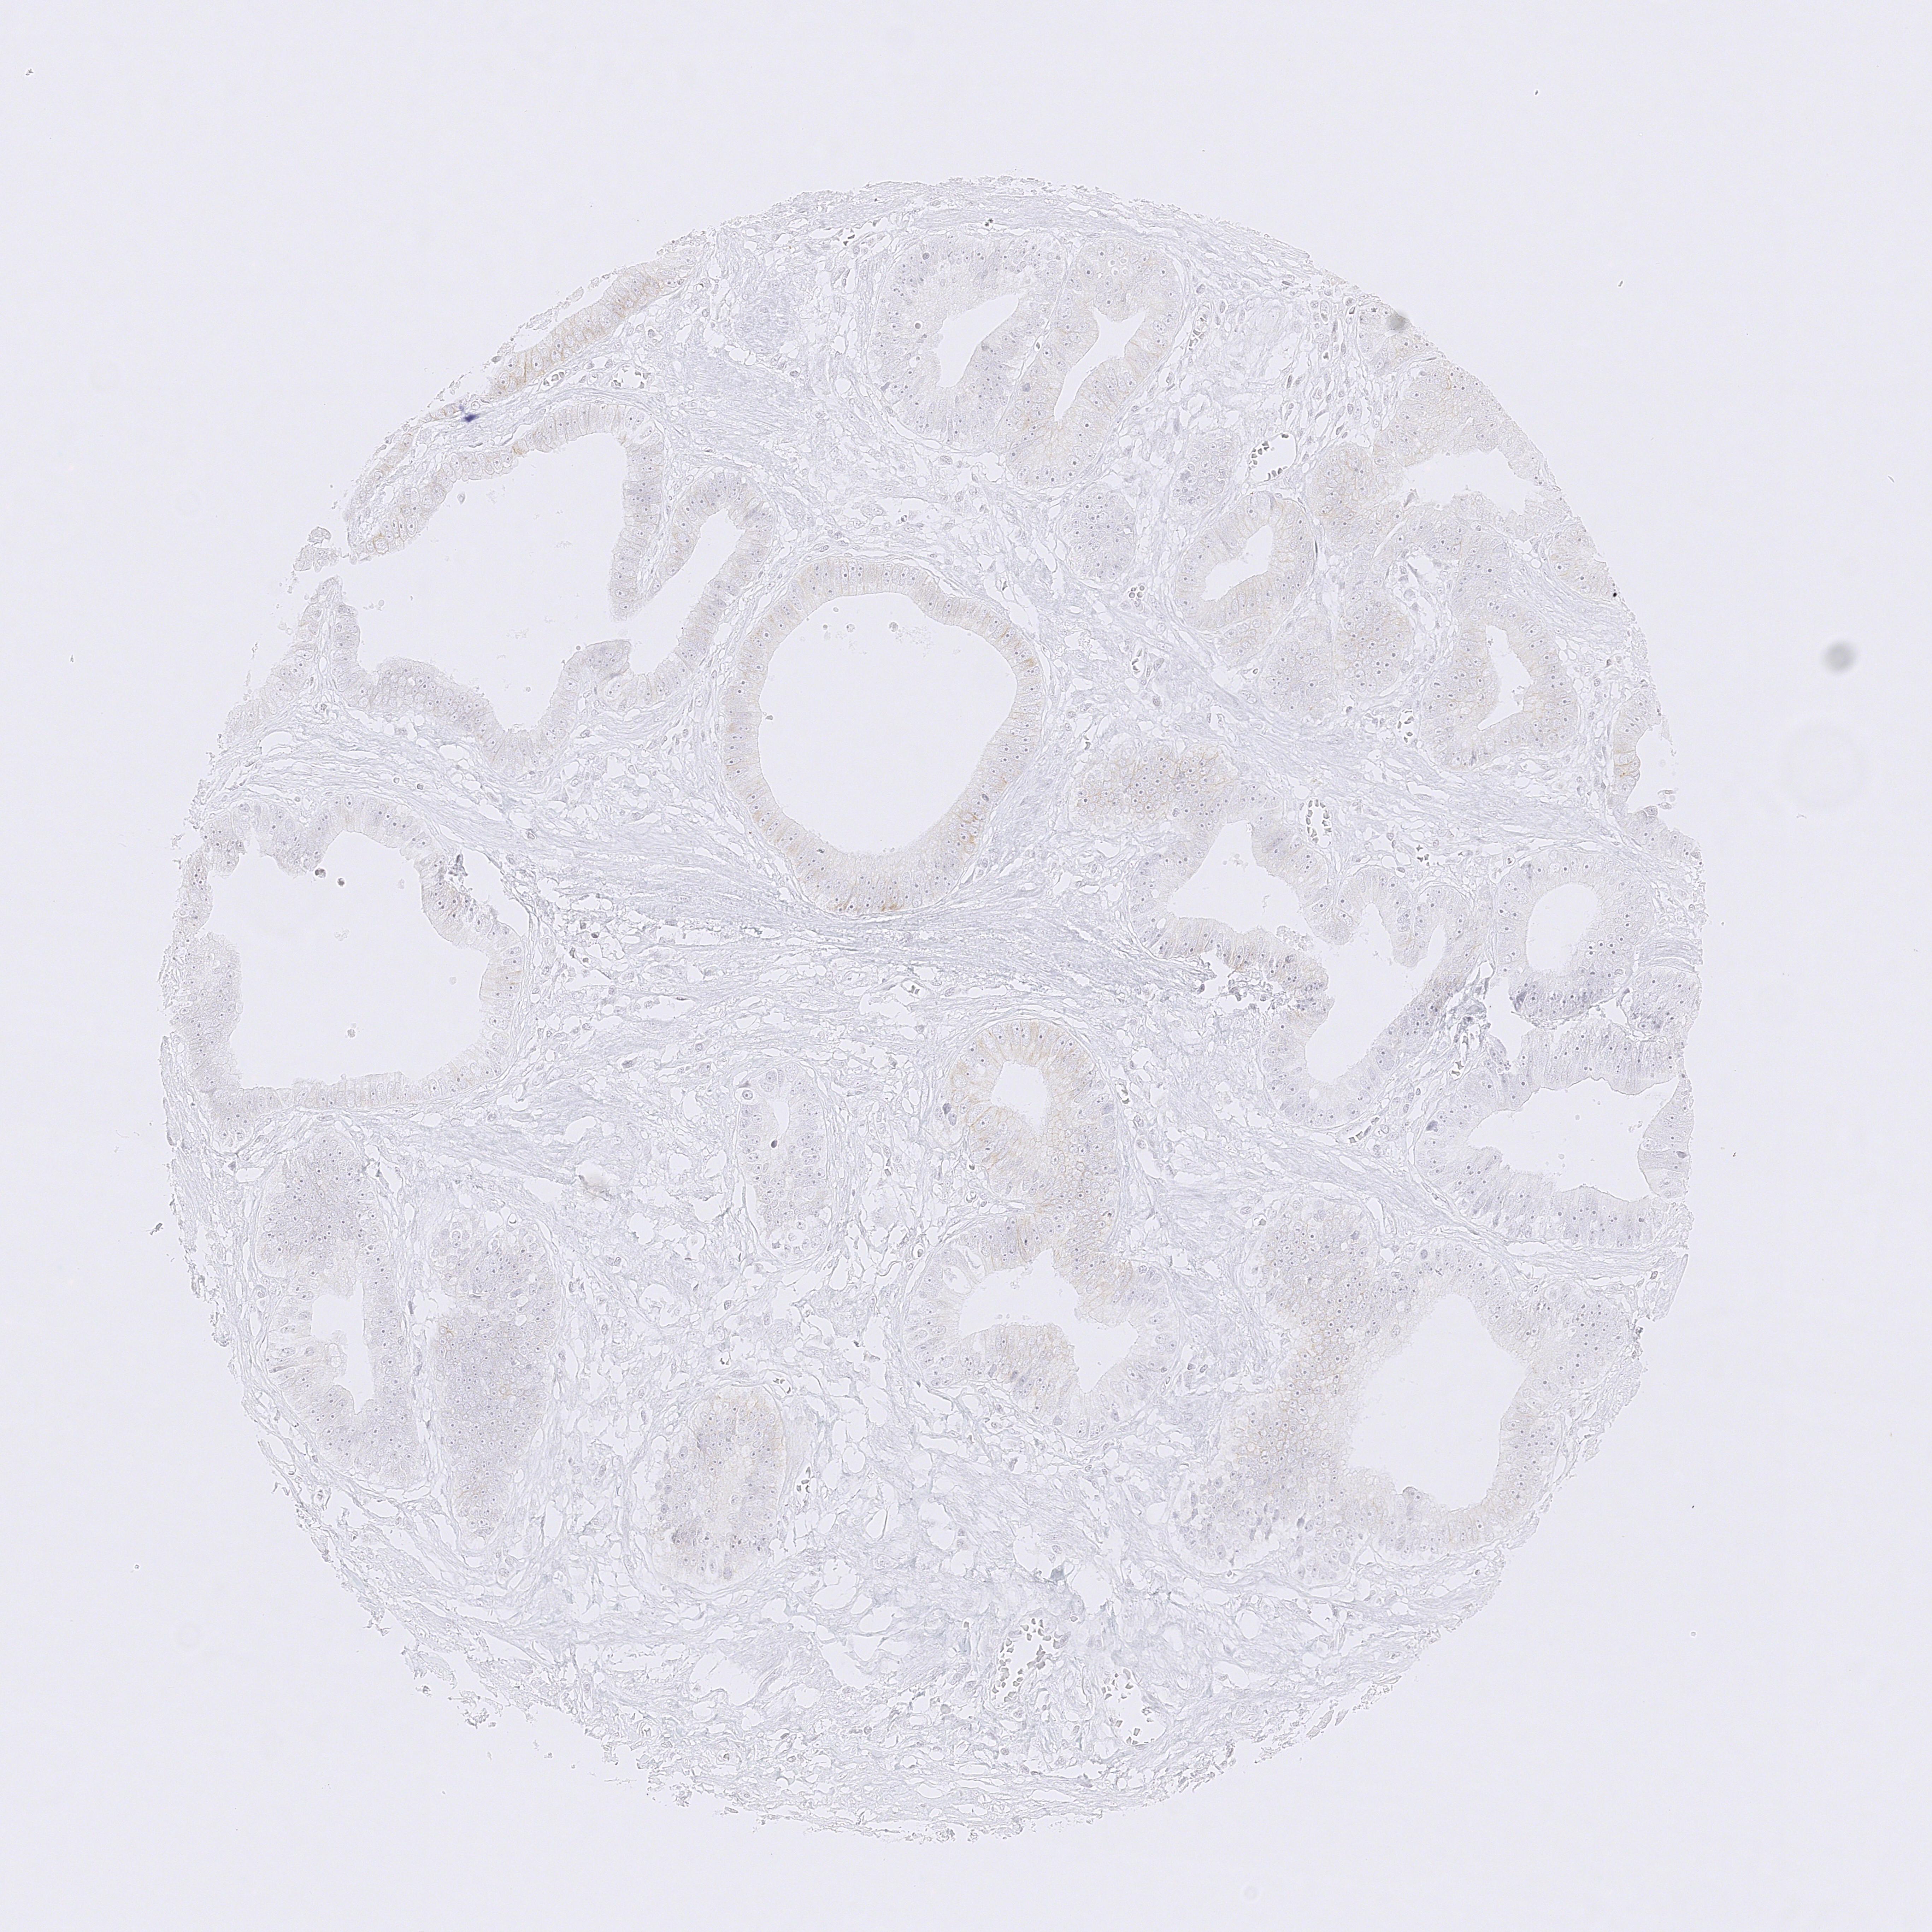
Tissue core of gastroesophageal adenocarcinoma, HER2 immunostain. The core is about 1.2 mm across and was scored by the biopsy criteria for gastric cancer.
IHC score: 0
Interpretation: negative